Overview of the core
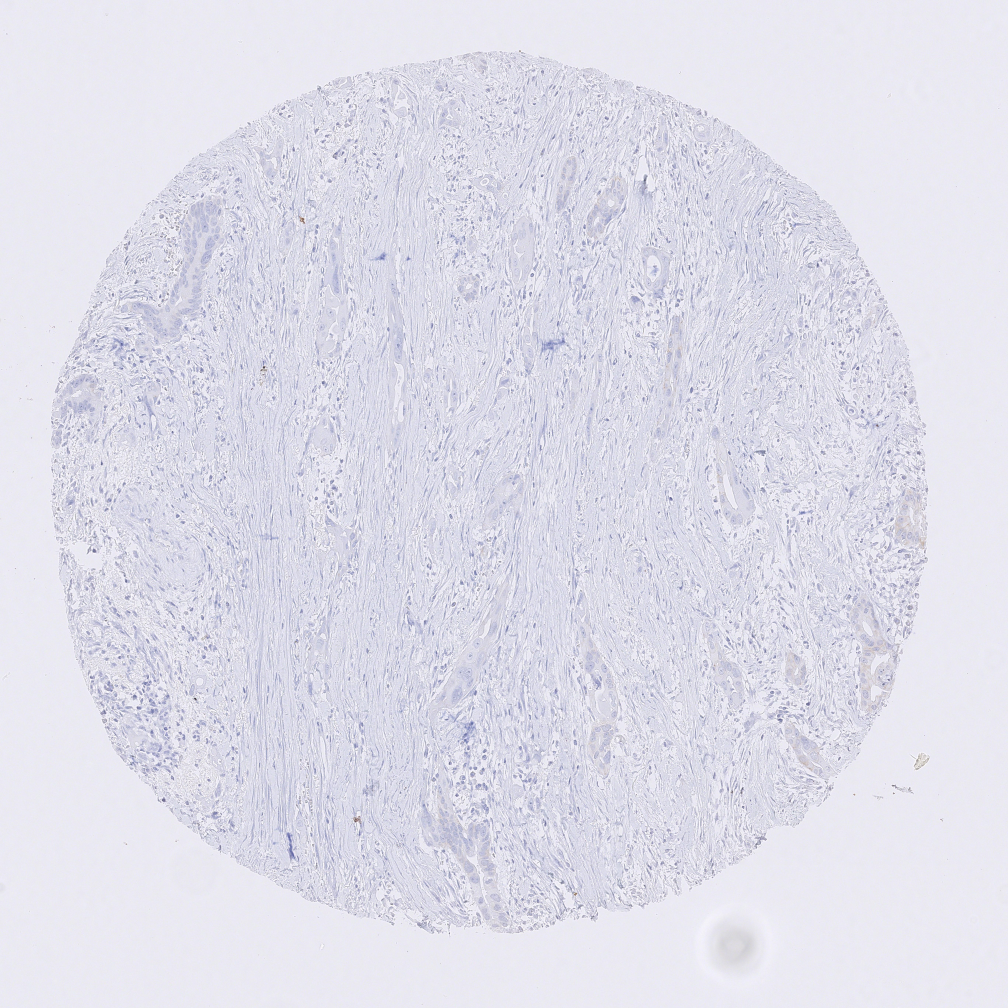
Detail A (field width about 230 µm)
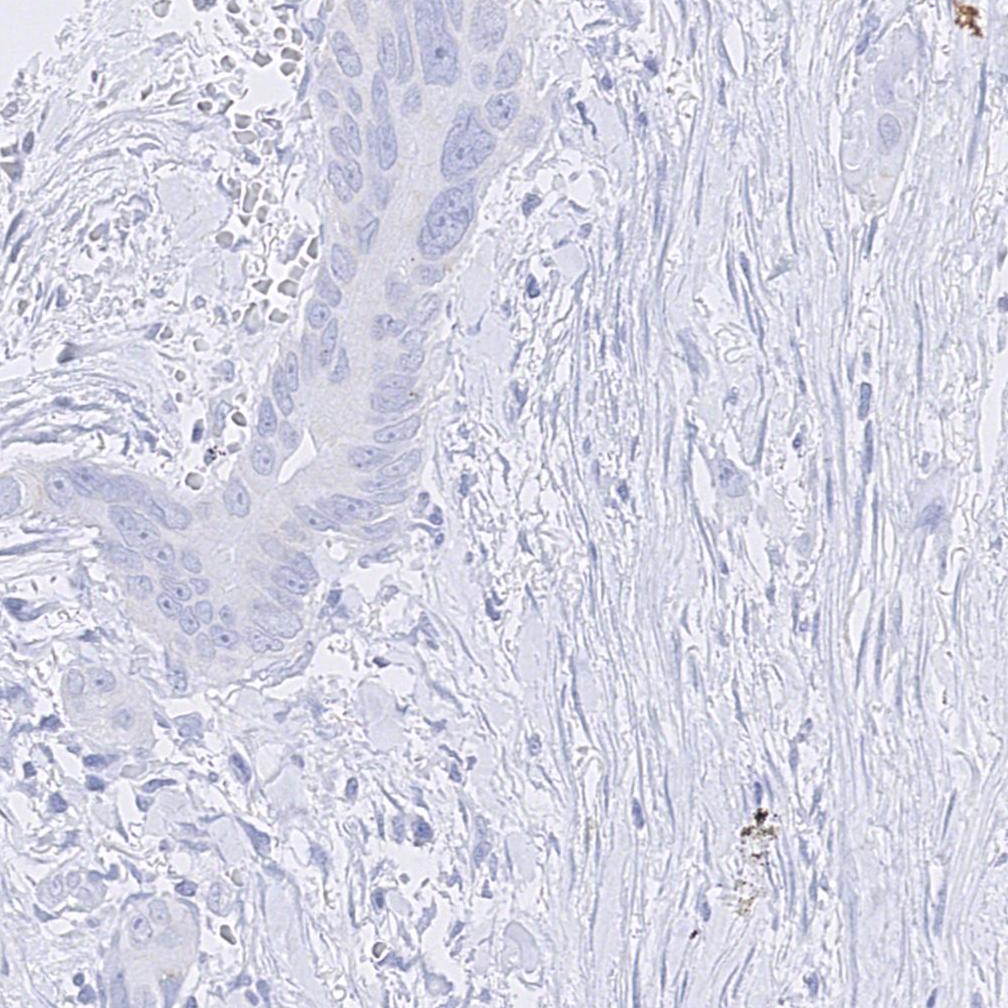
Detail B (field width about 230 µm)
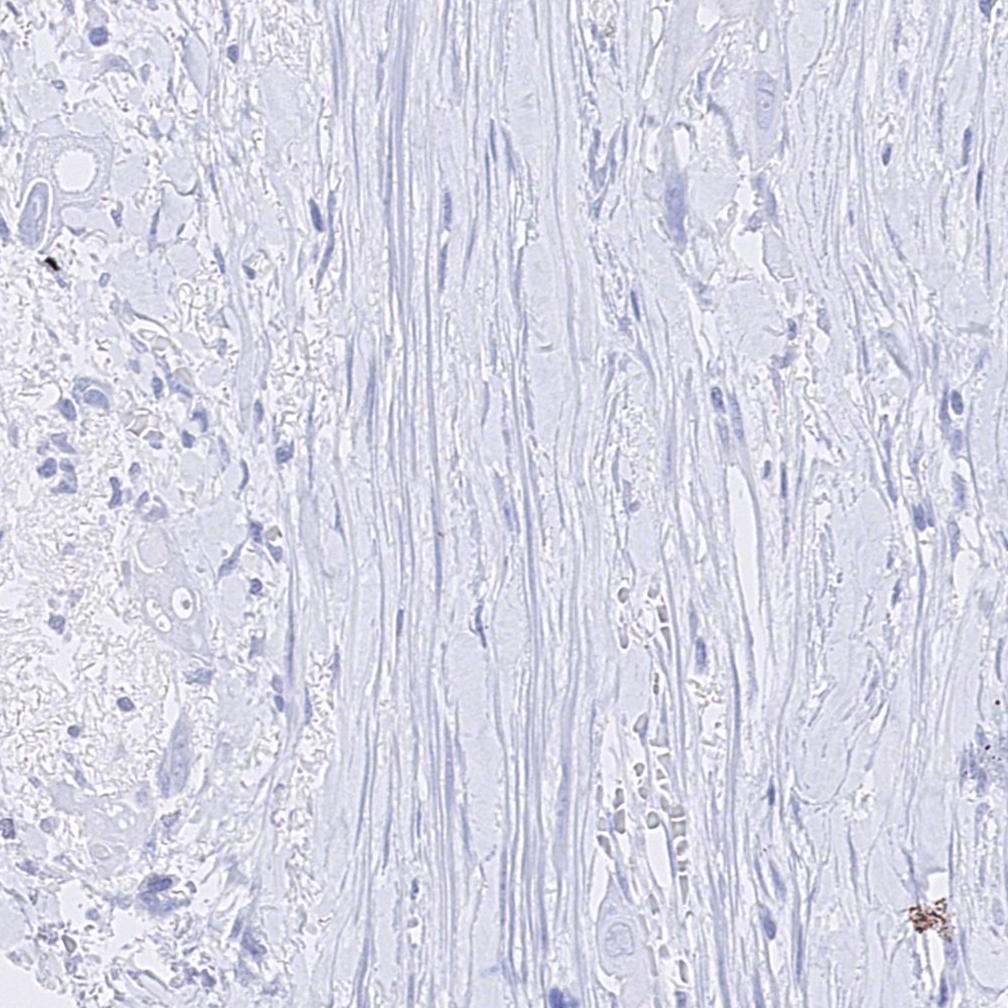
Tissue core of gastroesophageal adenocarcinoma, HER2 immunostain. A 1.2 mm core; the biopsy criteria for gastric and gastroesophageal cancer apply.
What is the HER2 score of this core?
HER2 score: 0 (negative).